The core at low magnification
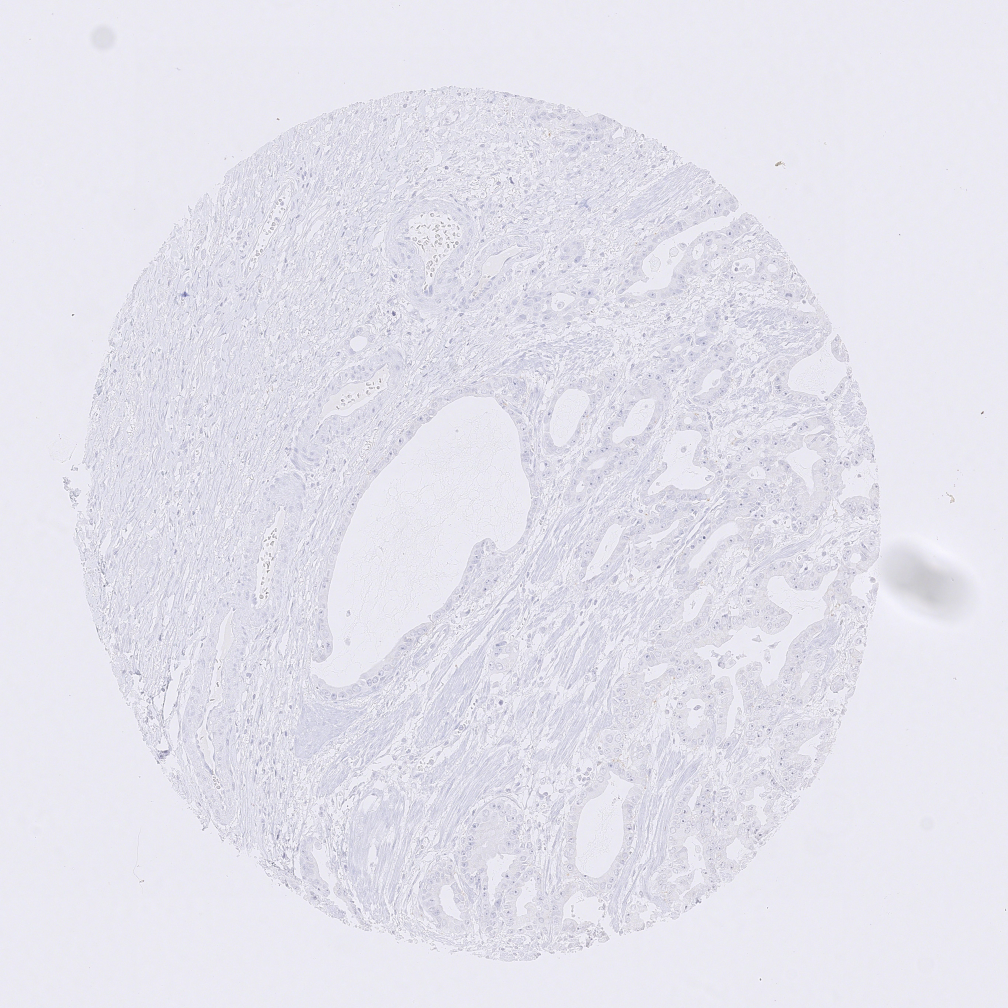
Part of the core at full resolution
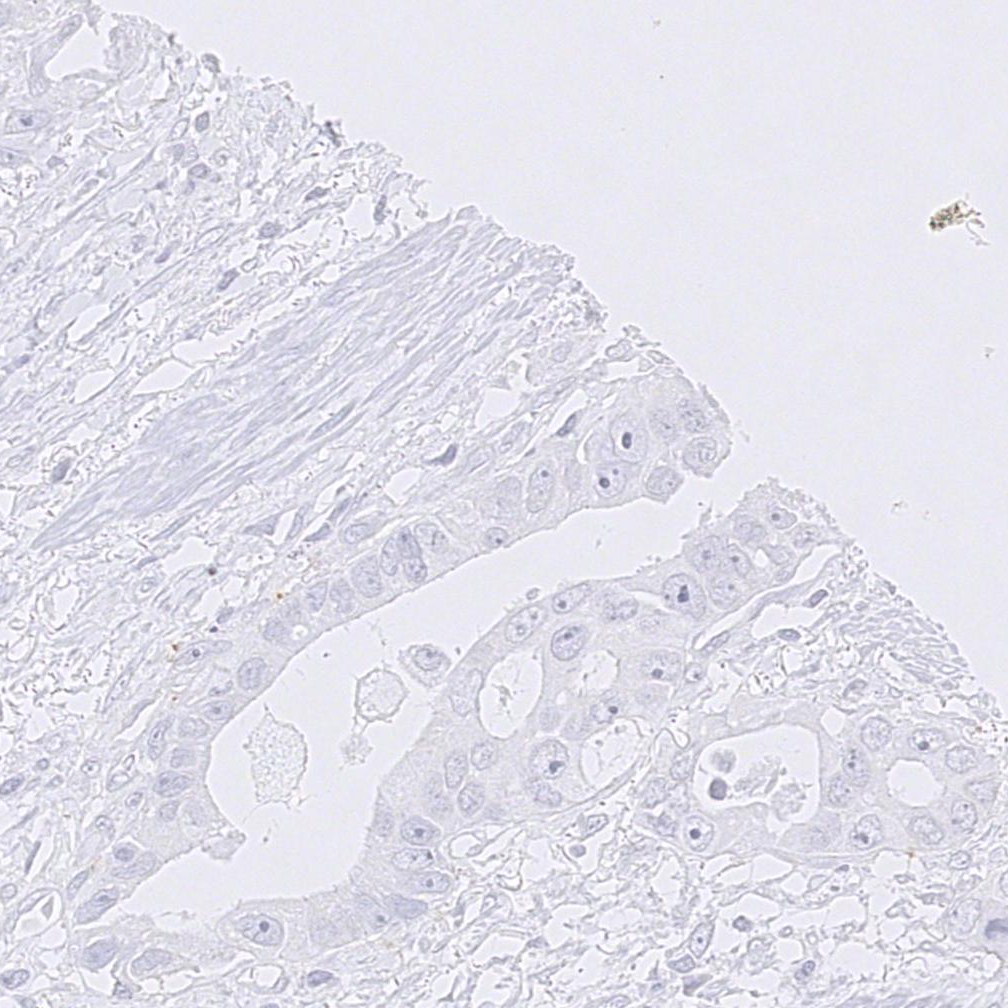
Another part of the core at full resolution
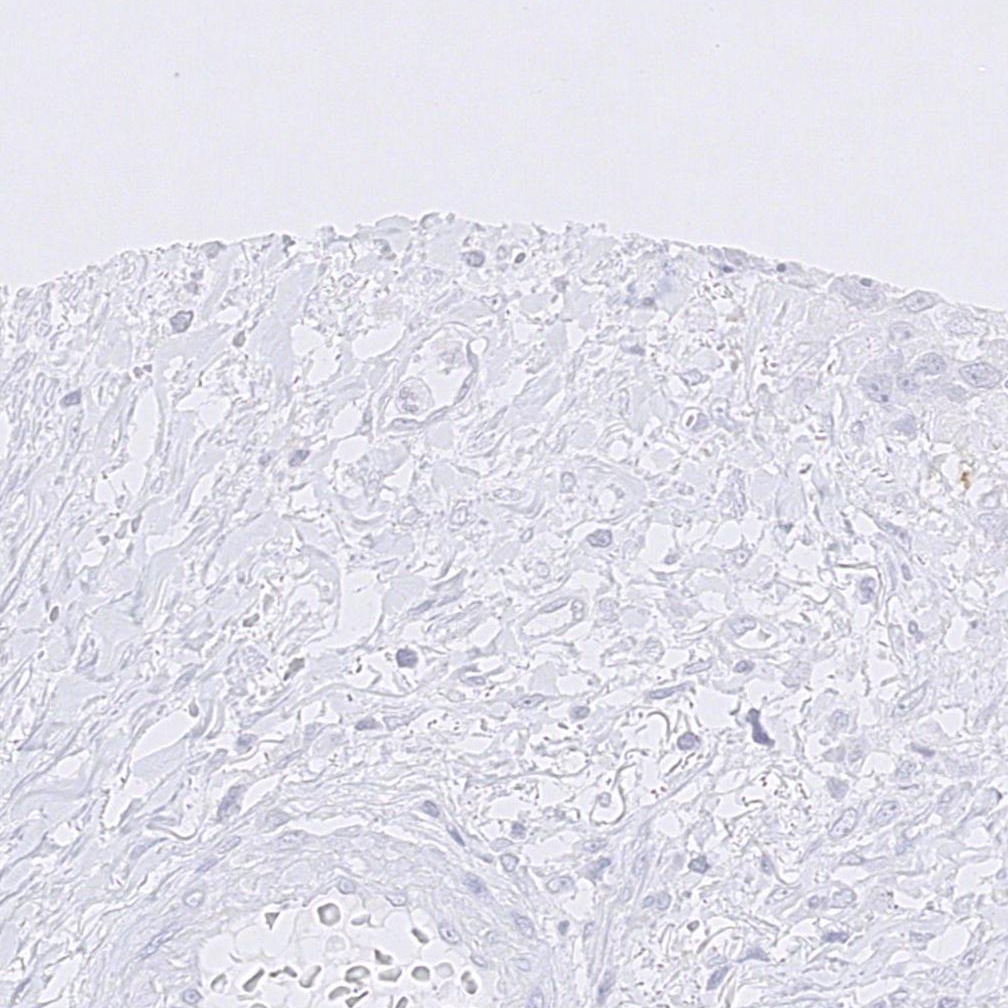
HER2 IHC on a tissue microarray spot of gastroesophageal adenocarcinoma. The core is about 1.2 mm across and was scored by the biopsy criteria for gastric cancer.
IHC score: 0, negative. This score means no membrane staining, or staining in fewer than 5 tumor cells.